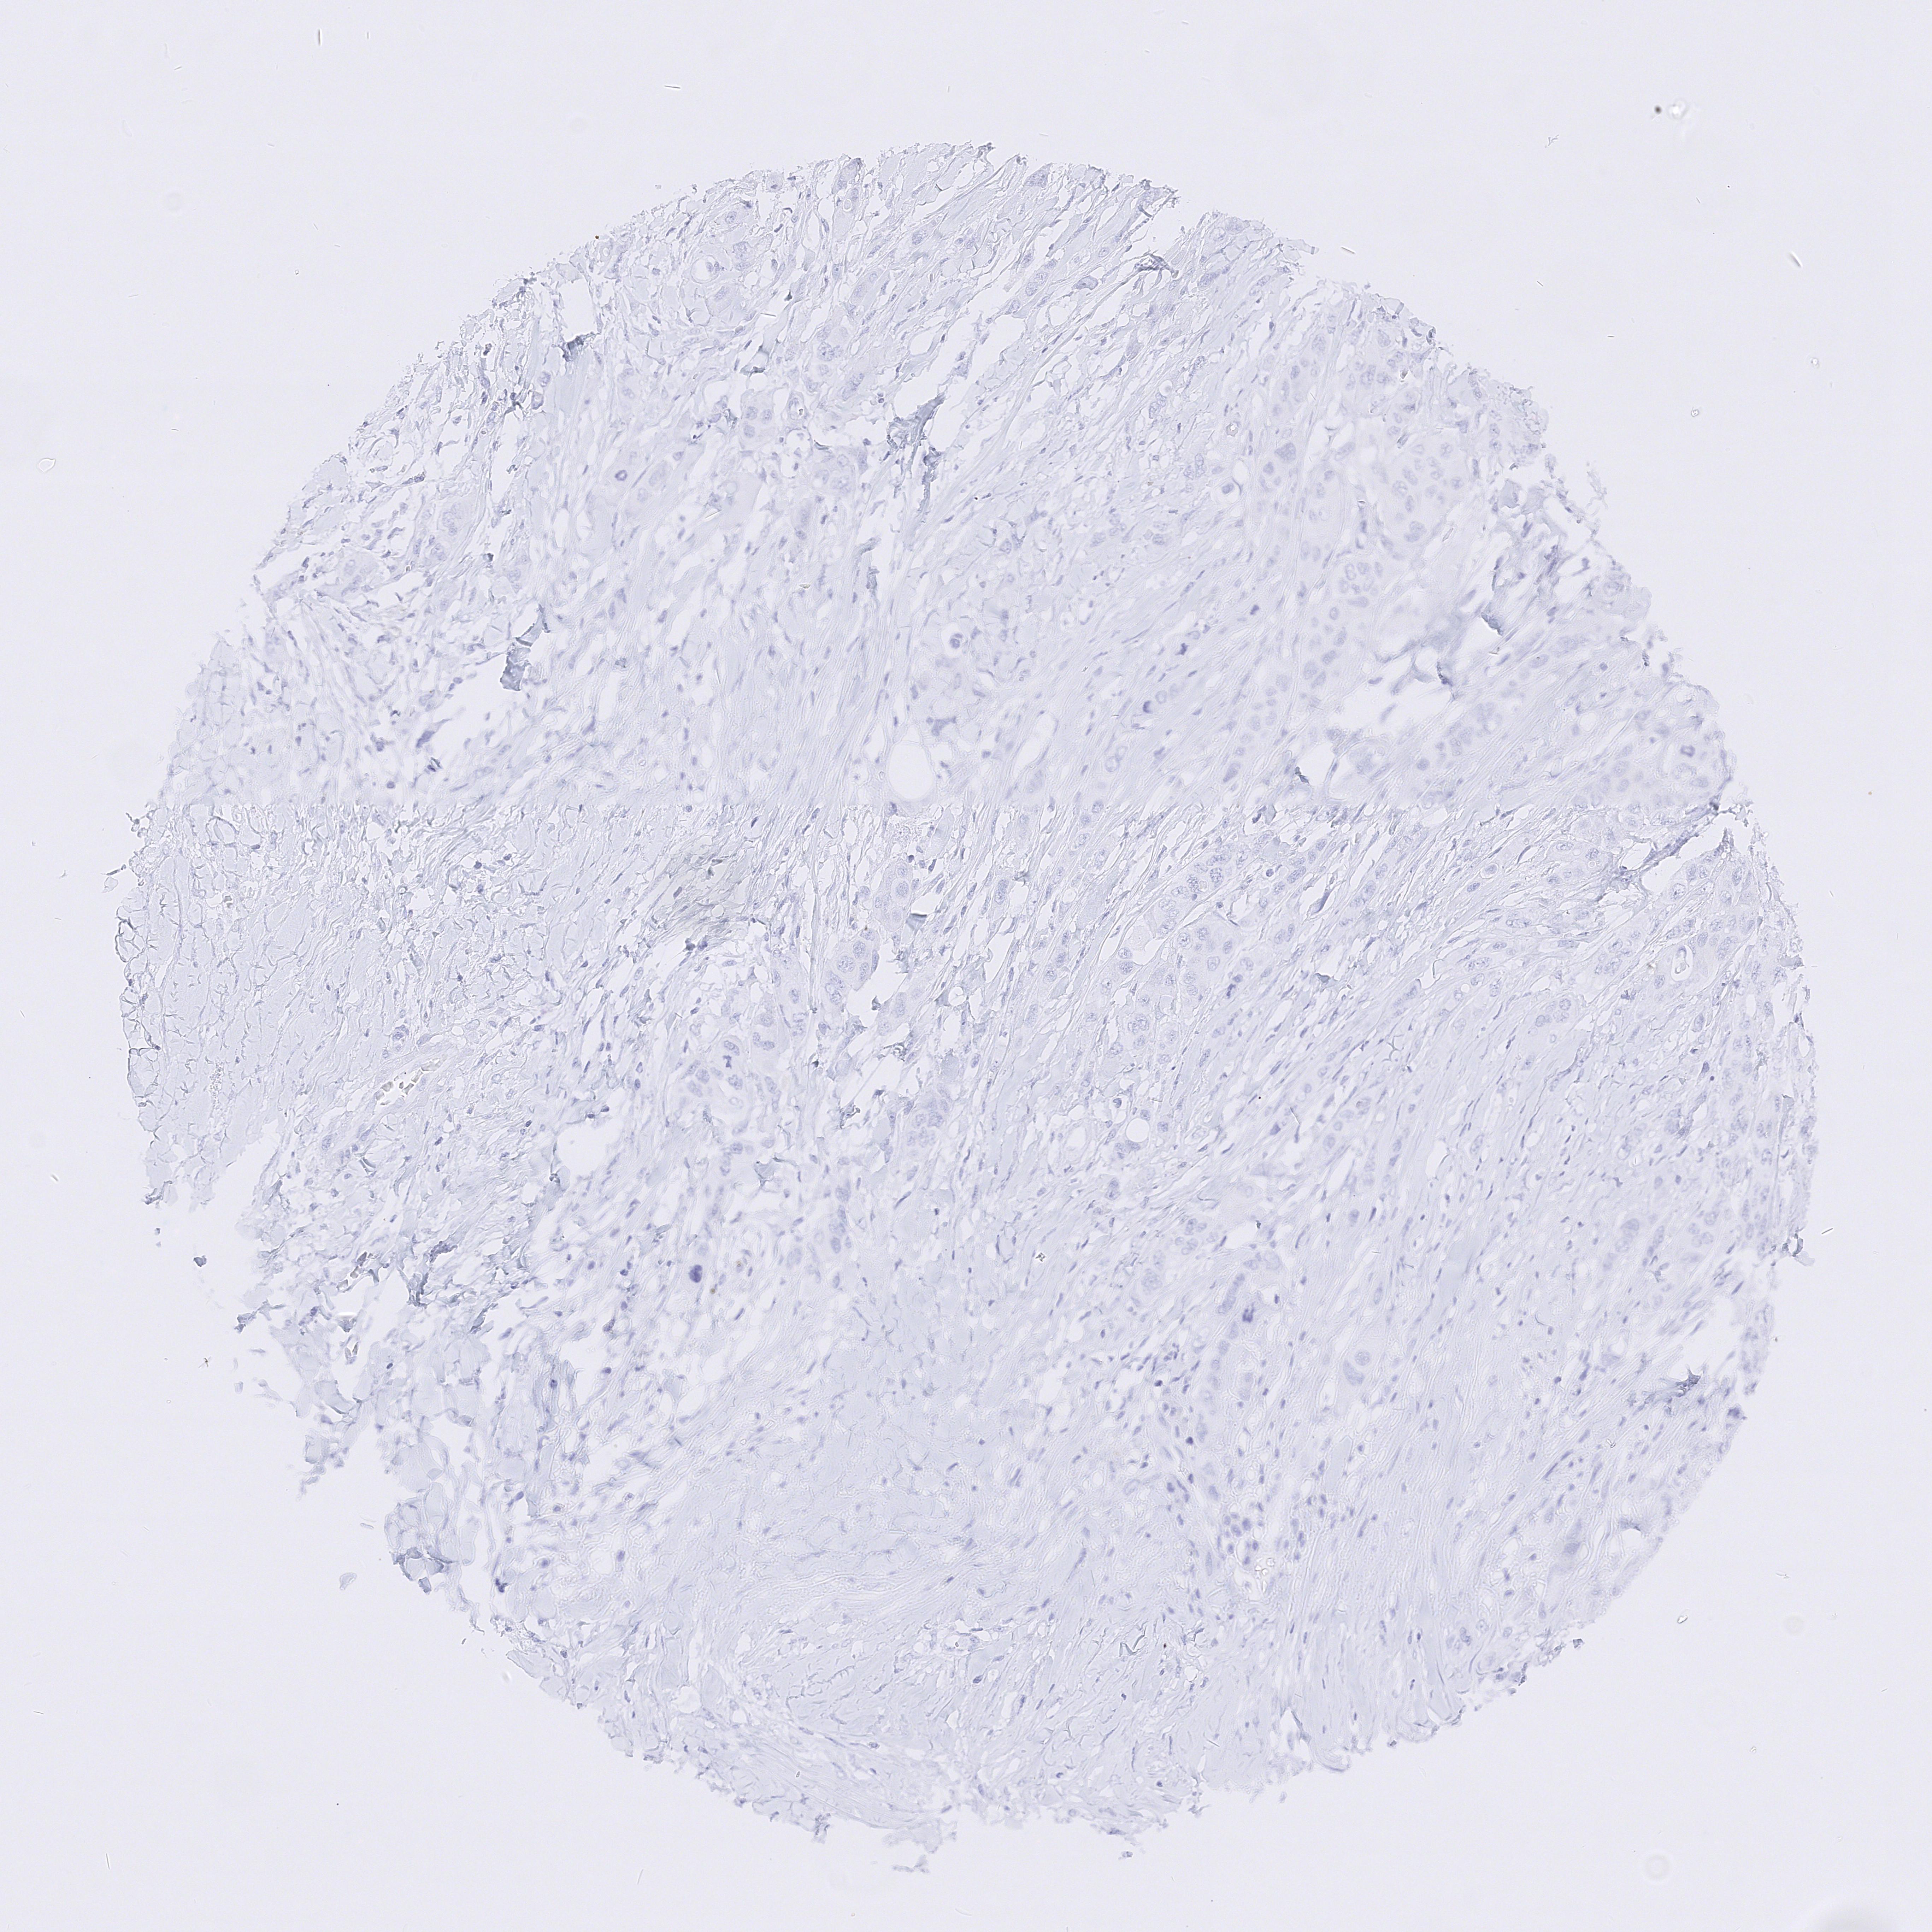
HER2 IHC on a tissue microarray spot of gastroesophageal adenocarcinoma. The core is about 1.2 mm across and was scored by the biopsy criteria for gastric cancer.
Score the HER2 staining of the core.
Score 0, which is negative.